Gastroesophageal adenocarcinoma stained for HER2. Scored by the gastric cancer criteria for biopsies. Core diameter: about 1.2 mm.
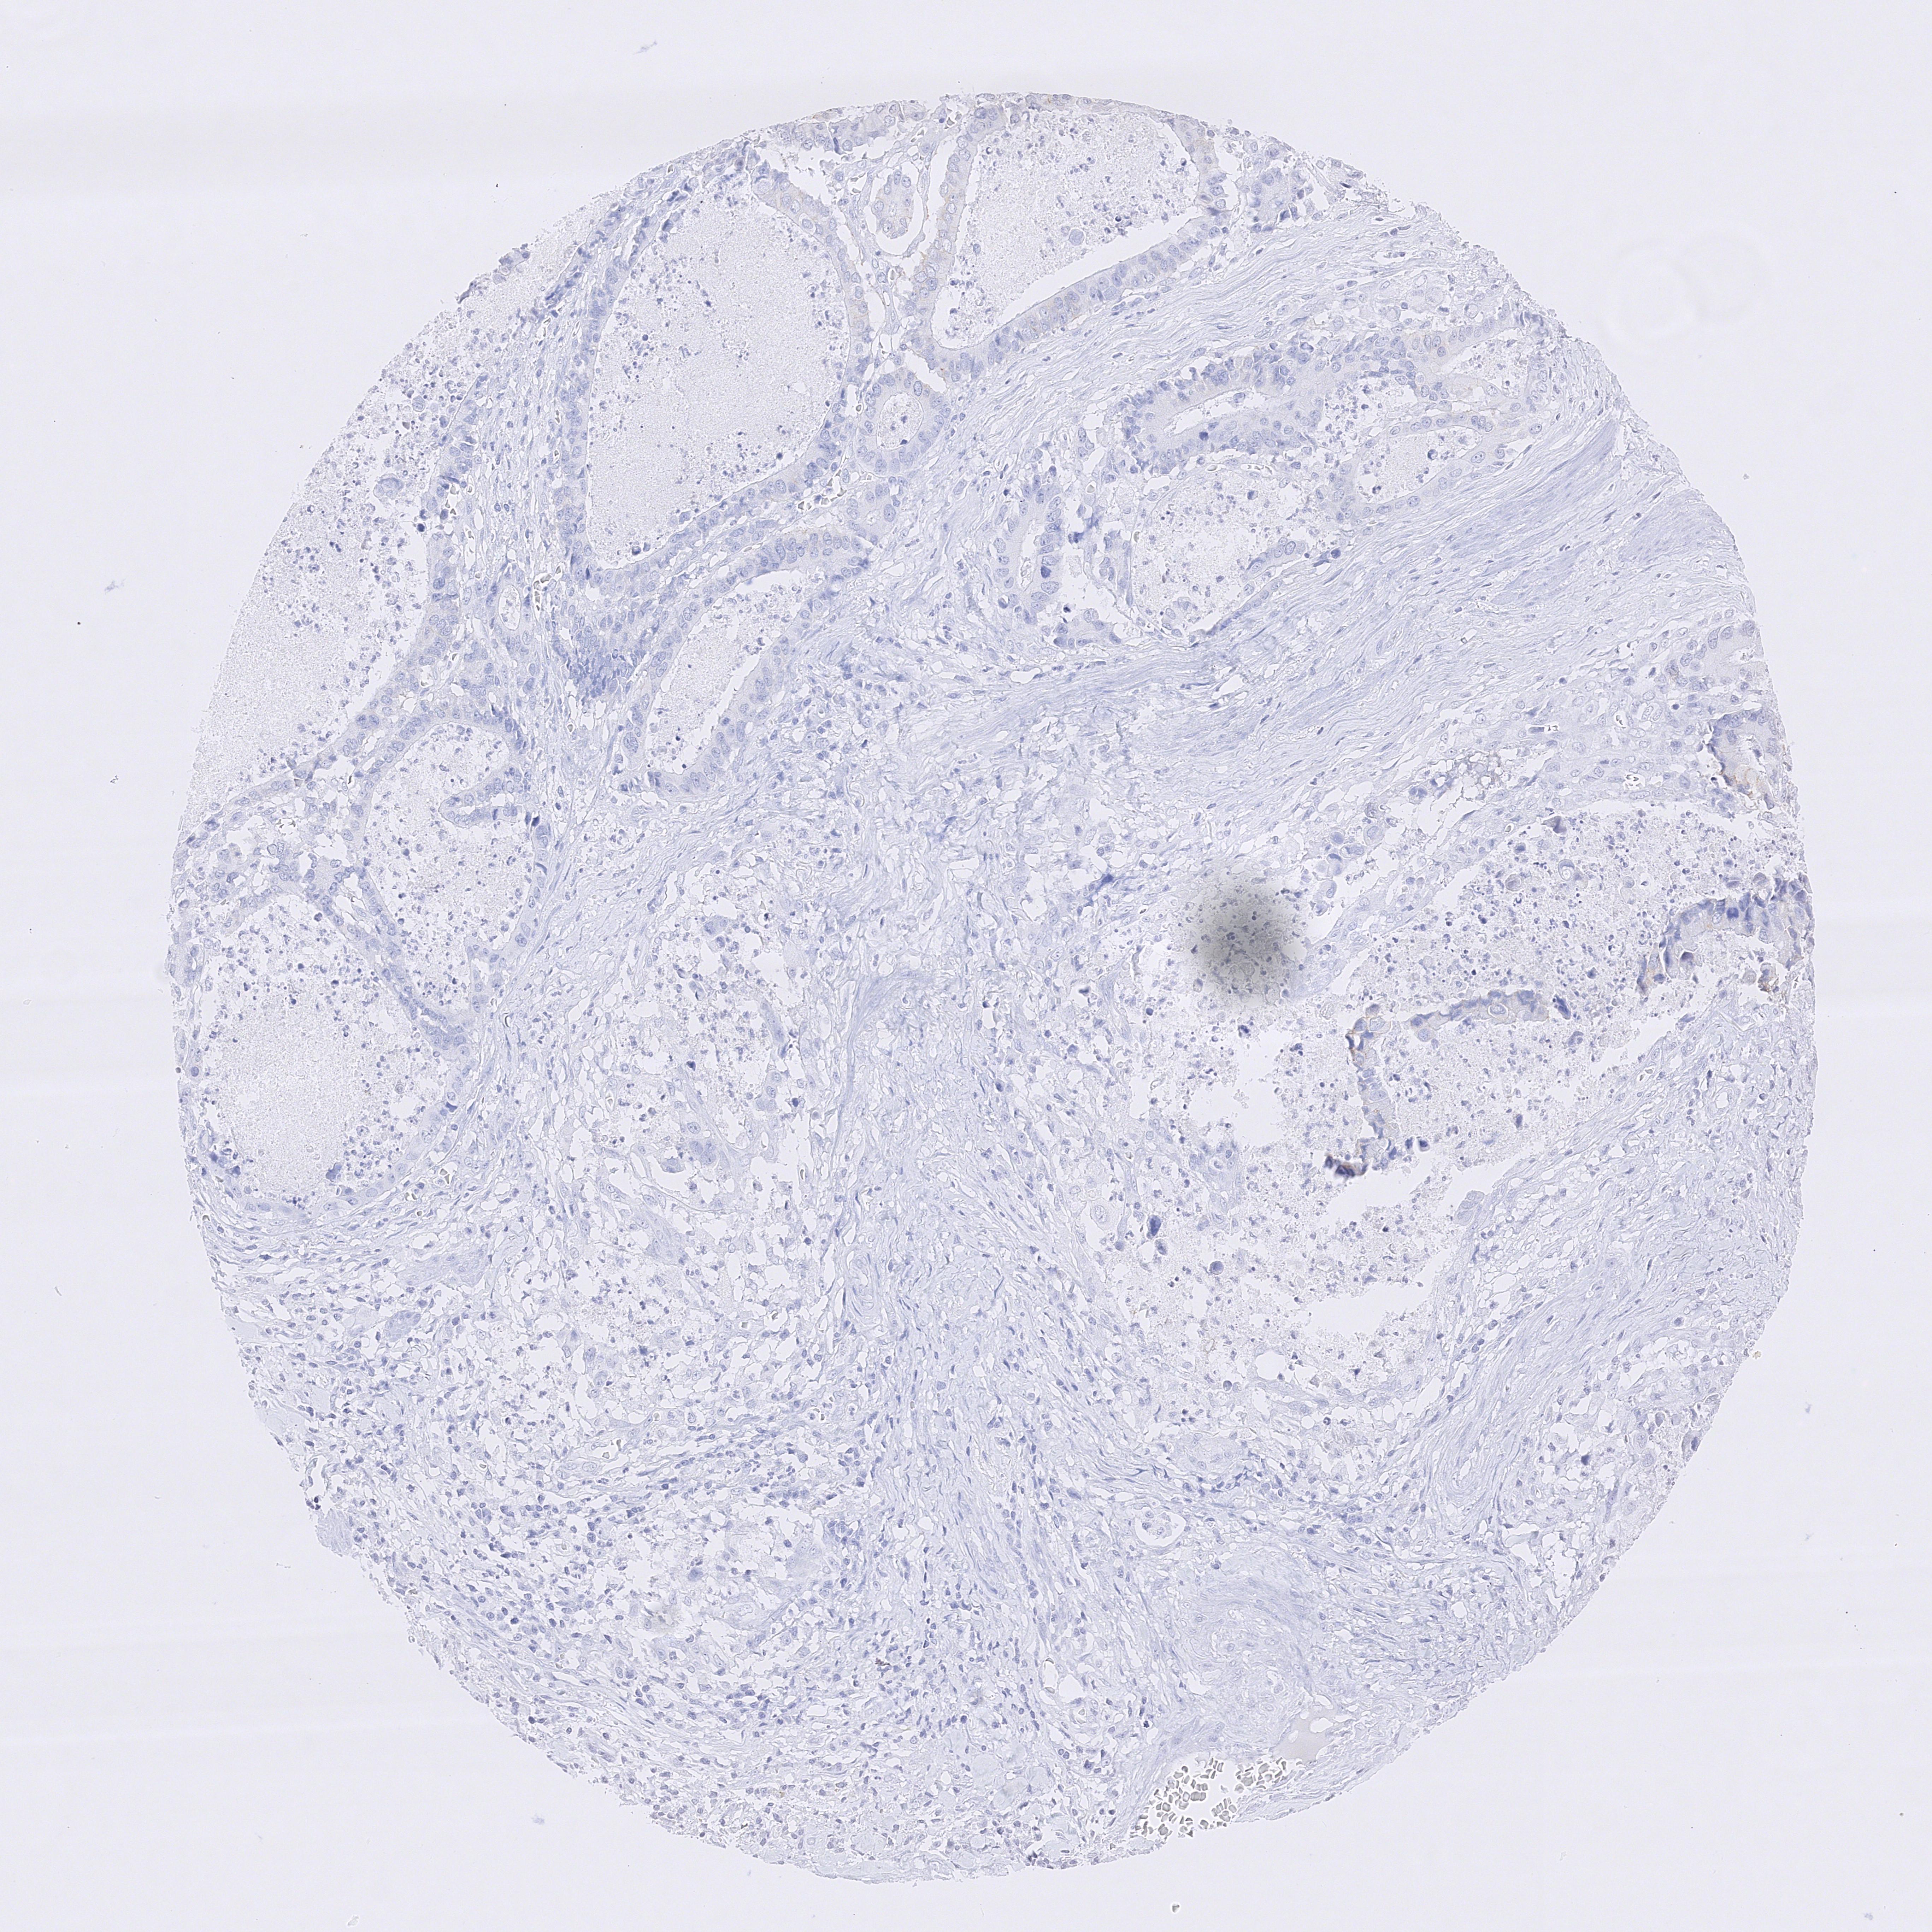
HER2 IHC score: 0, negative. This score means no group of 5 or more tumor cells with membrane staining.